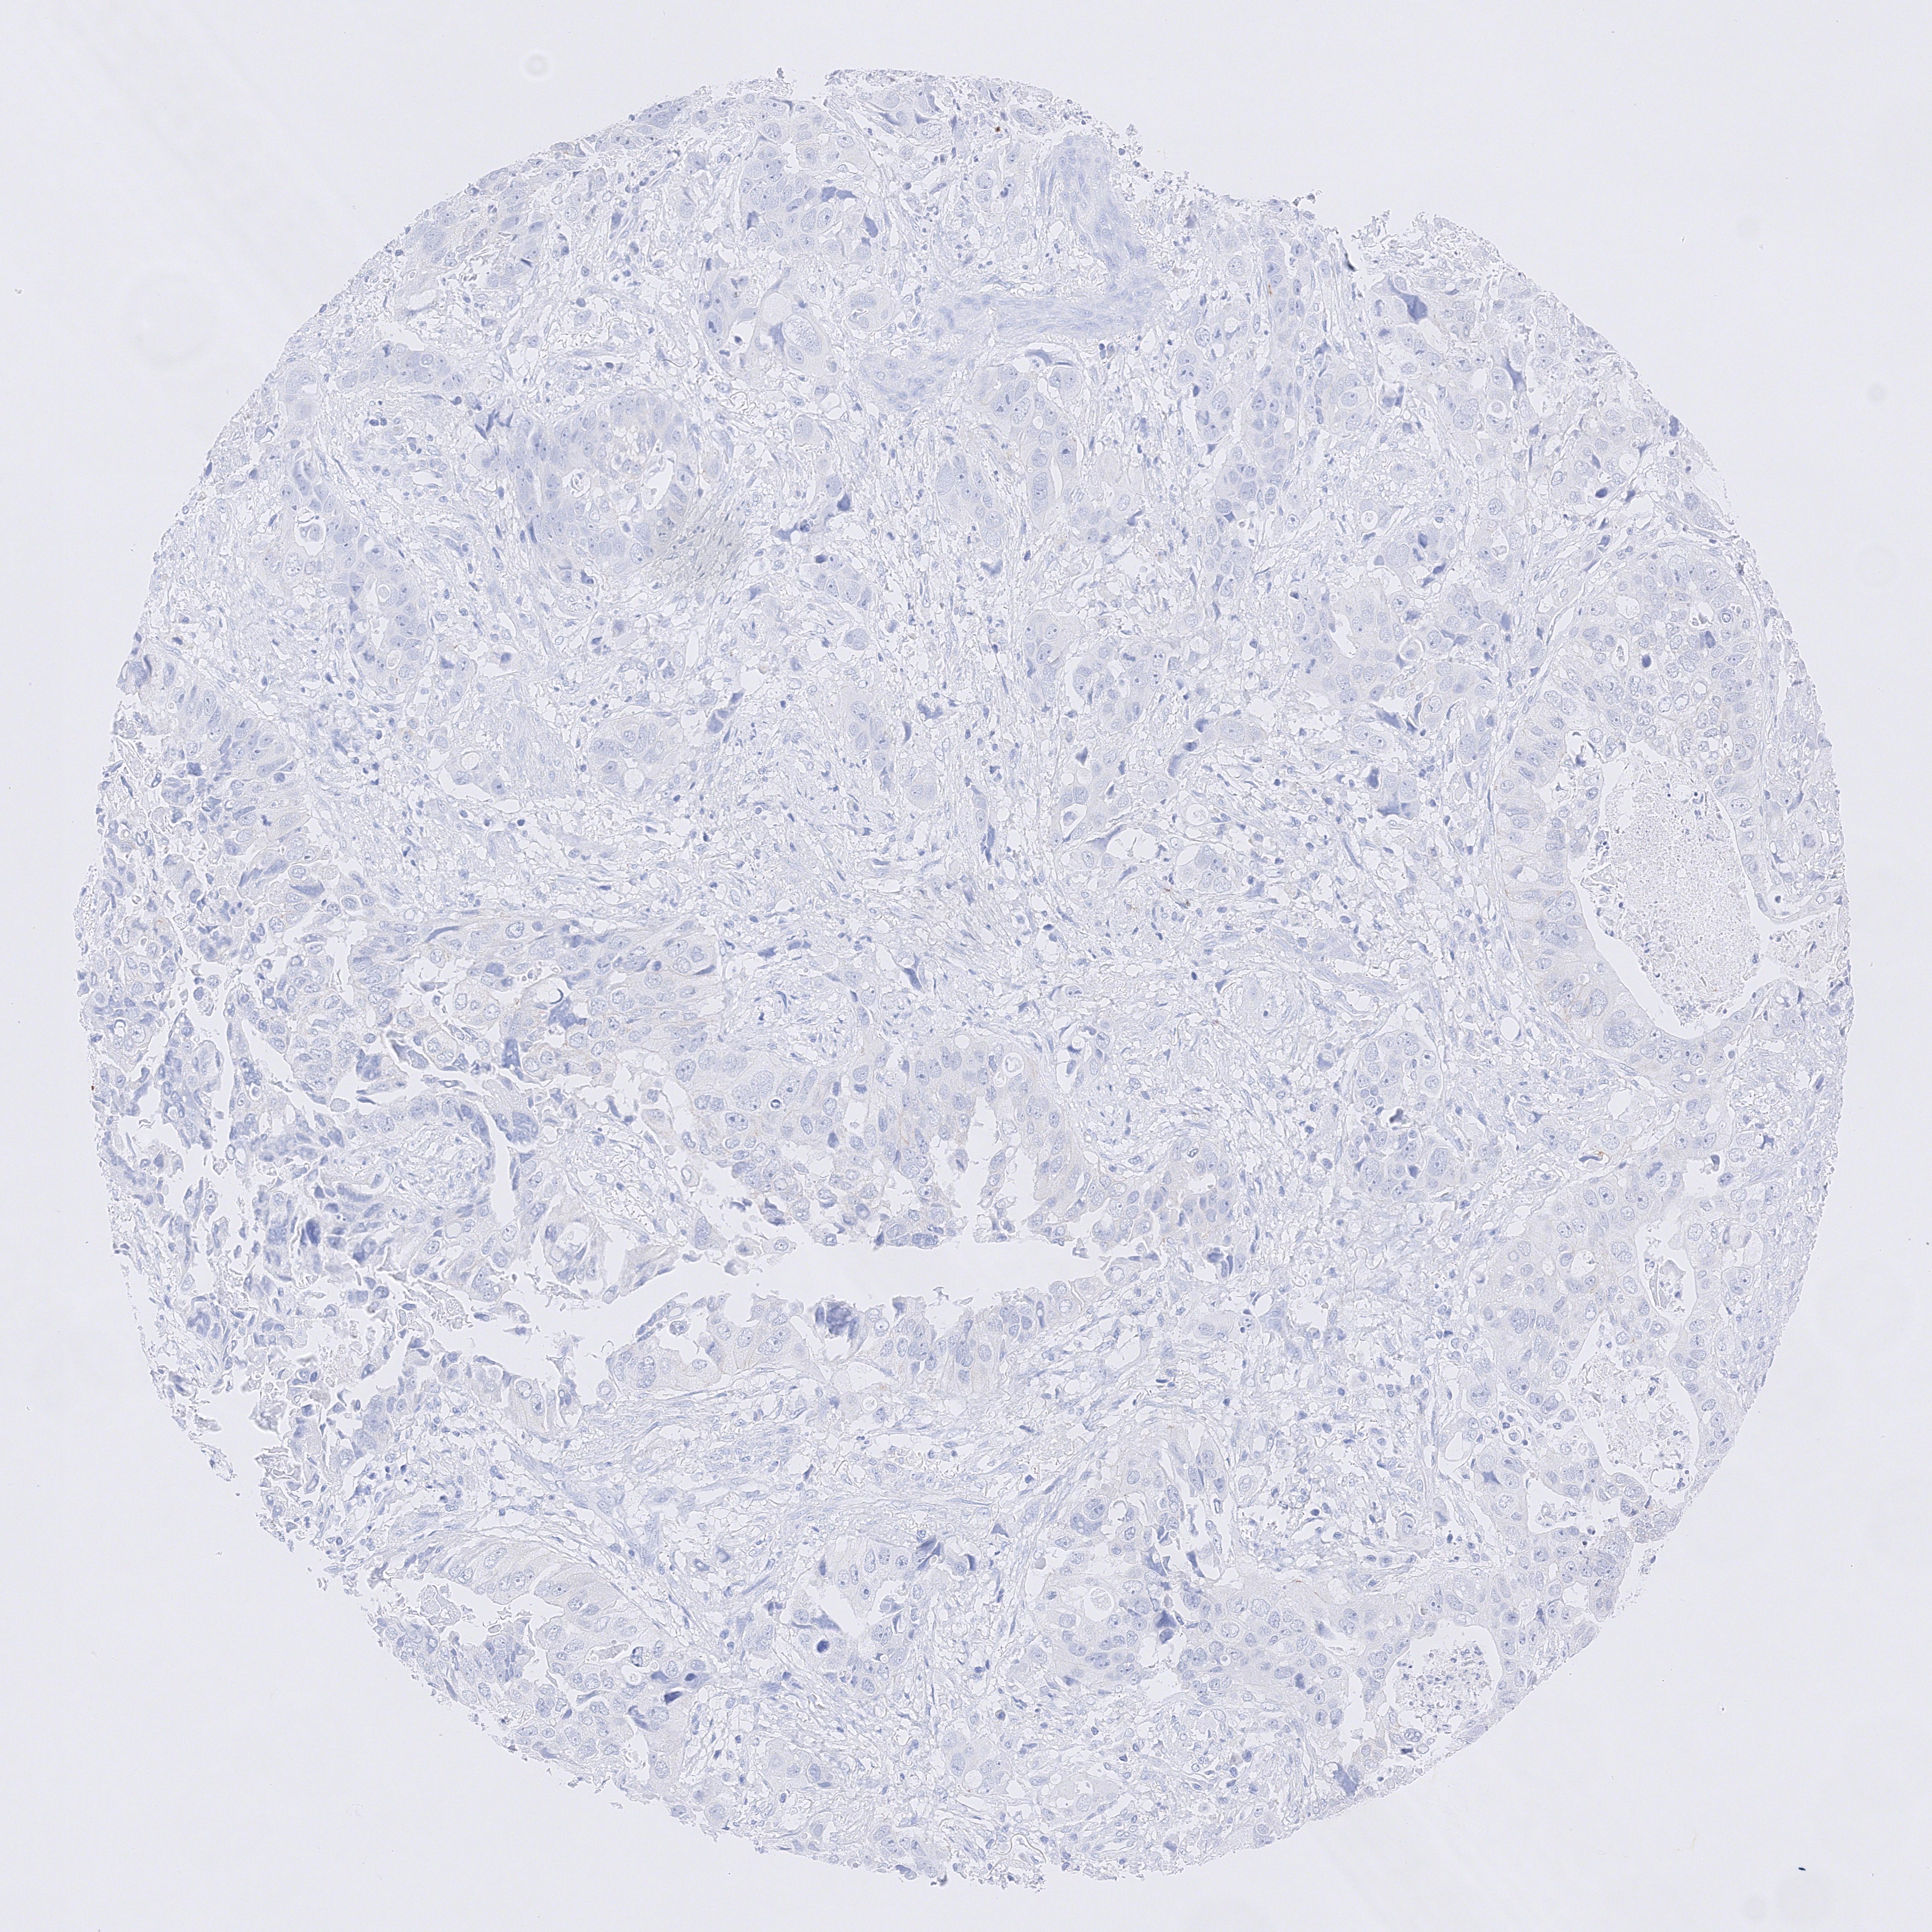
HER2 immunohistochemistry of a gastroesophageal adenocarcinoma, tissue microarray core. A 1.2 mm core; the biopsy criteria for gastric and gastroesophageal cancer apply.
HER2 status: negative